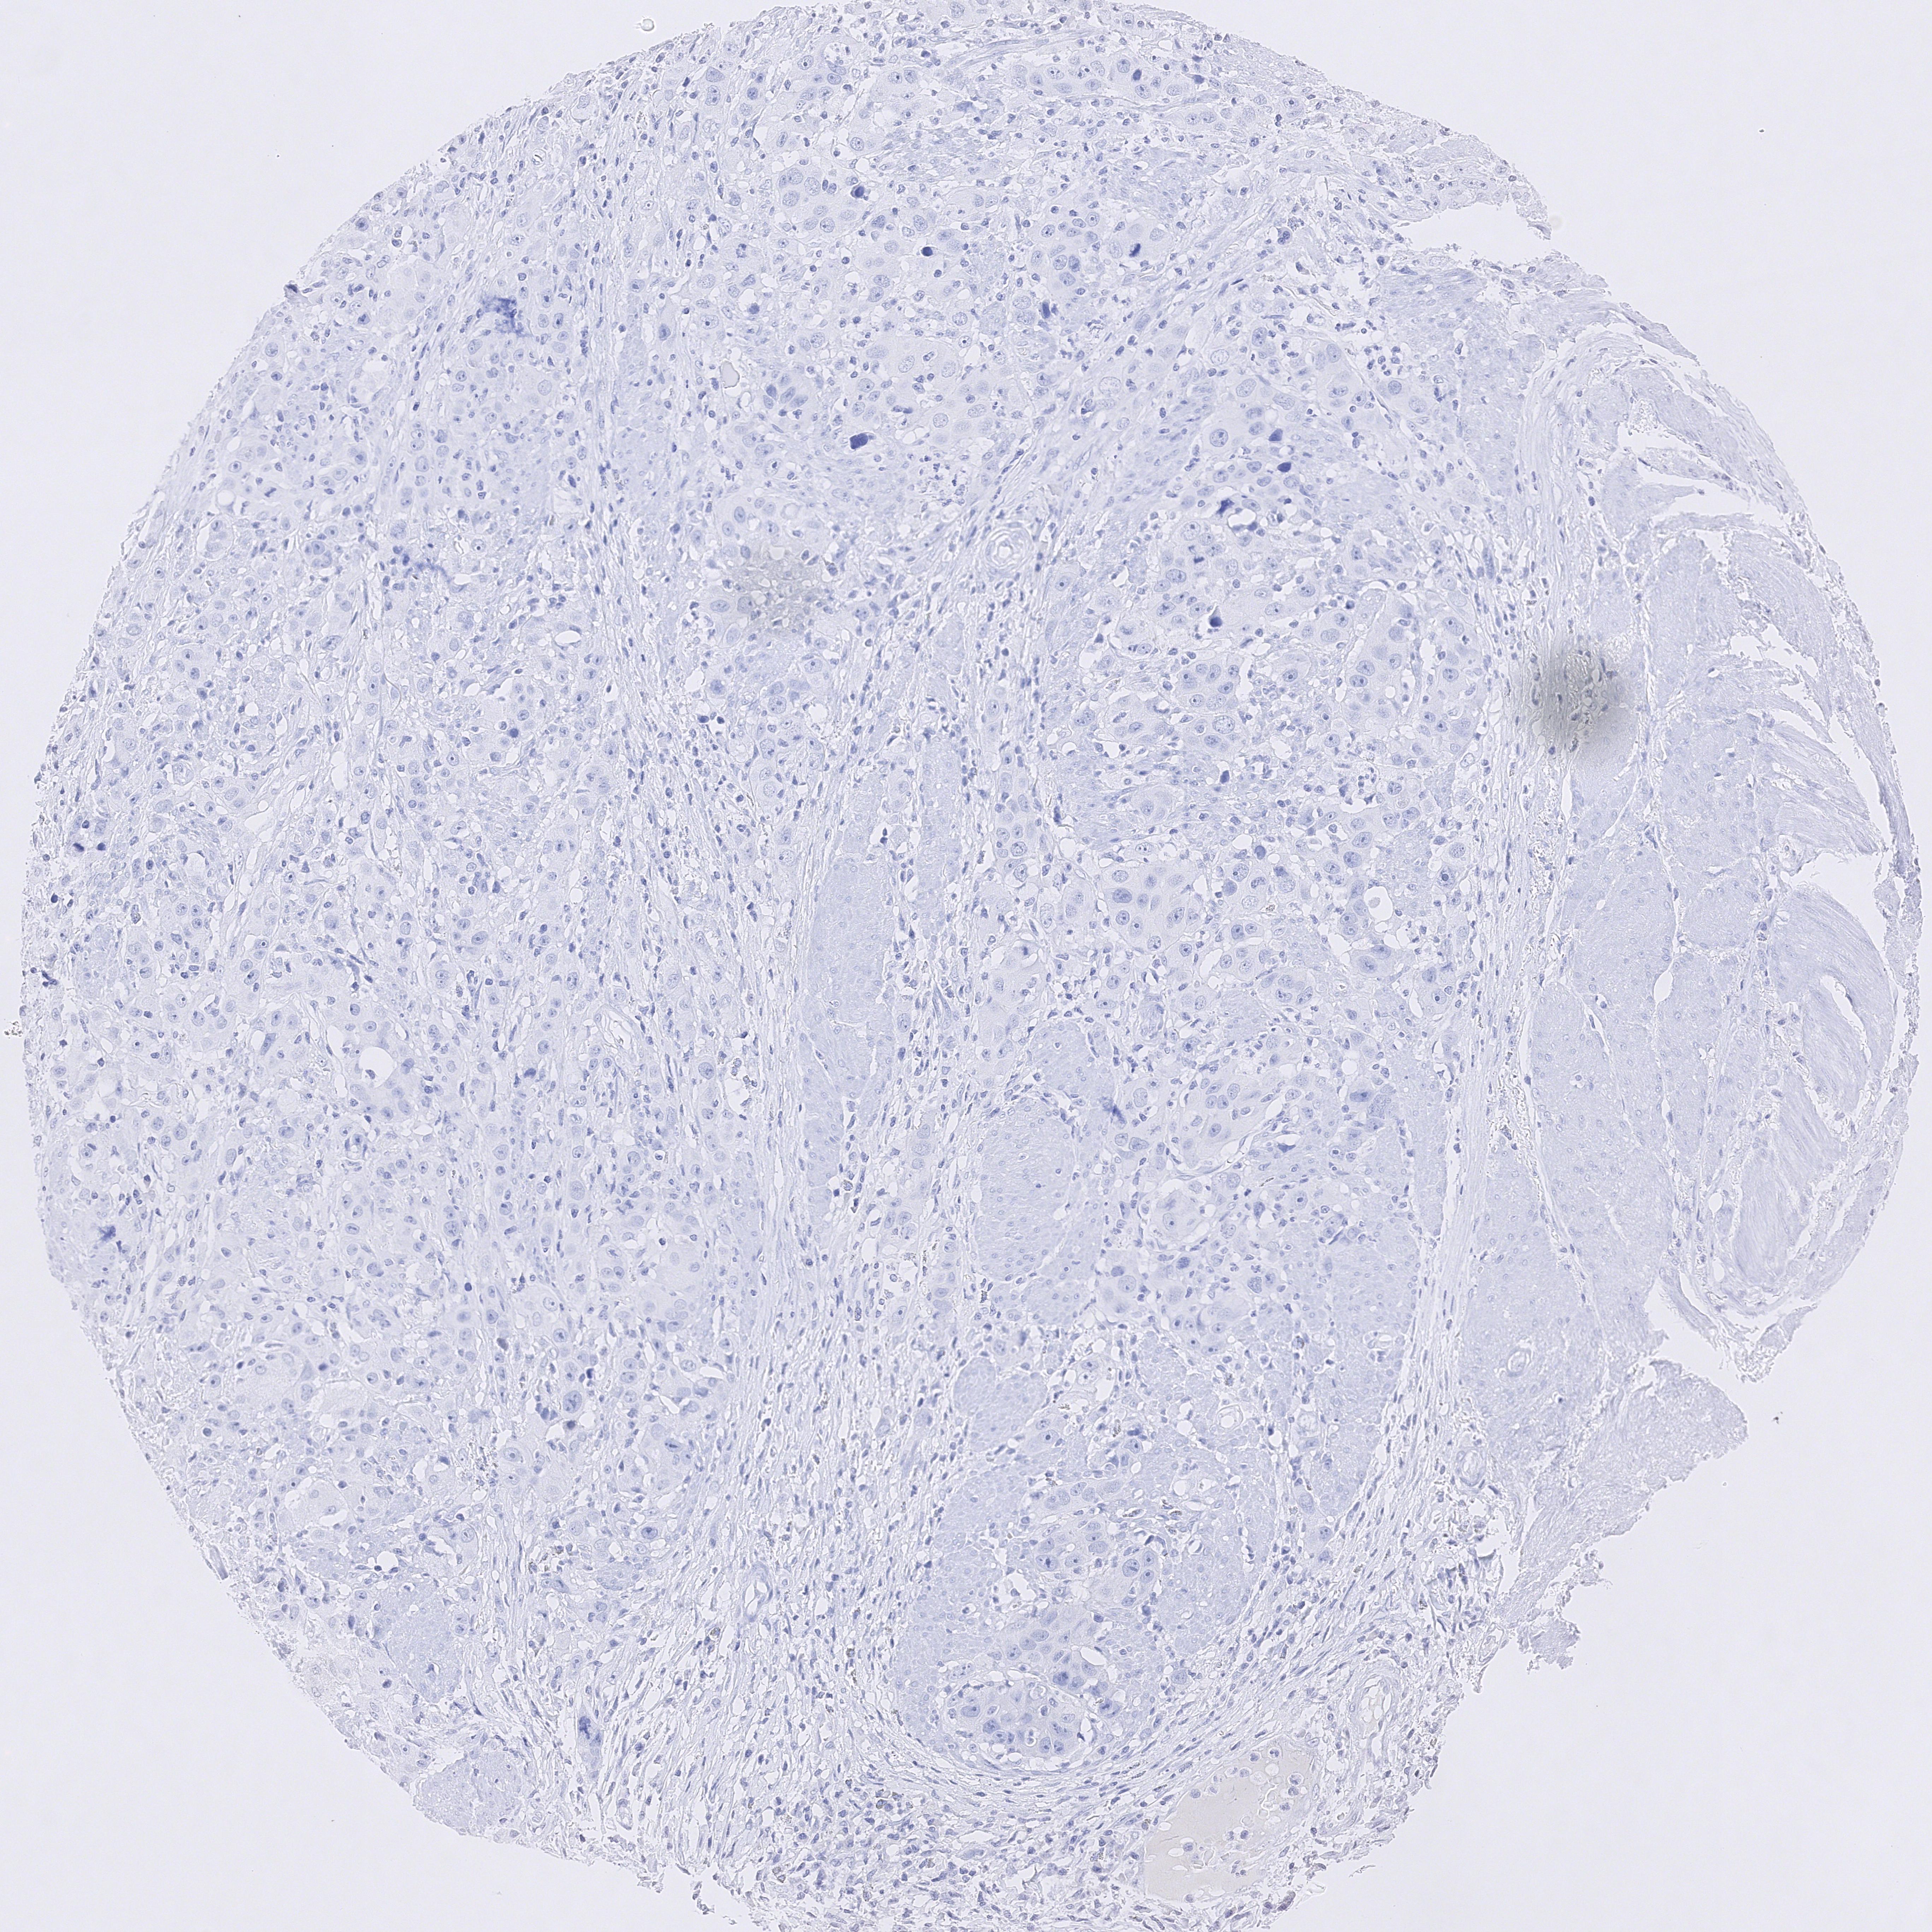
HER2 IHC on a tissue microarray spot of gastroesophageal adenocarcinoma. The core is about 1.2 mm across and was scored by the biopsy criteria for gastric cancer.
IHC score: 0
Interpretation: negative